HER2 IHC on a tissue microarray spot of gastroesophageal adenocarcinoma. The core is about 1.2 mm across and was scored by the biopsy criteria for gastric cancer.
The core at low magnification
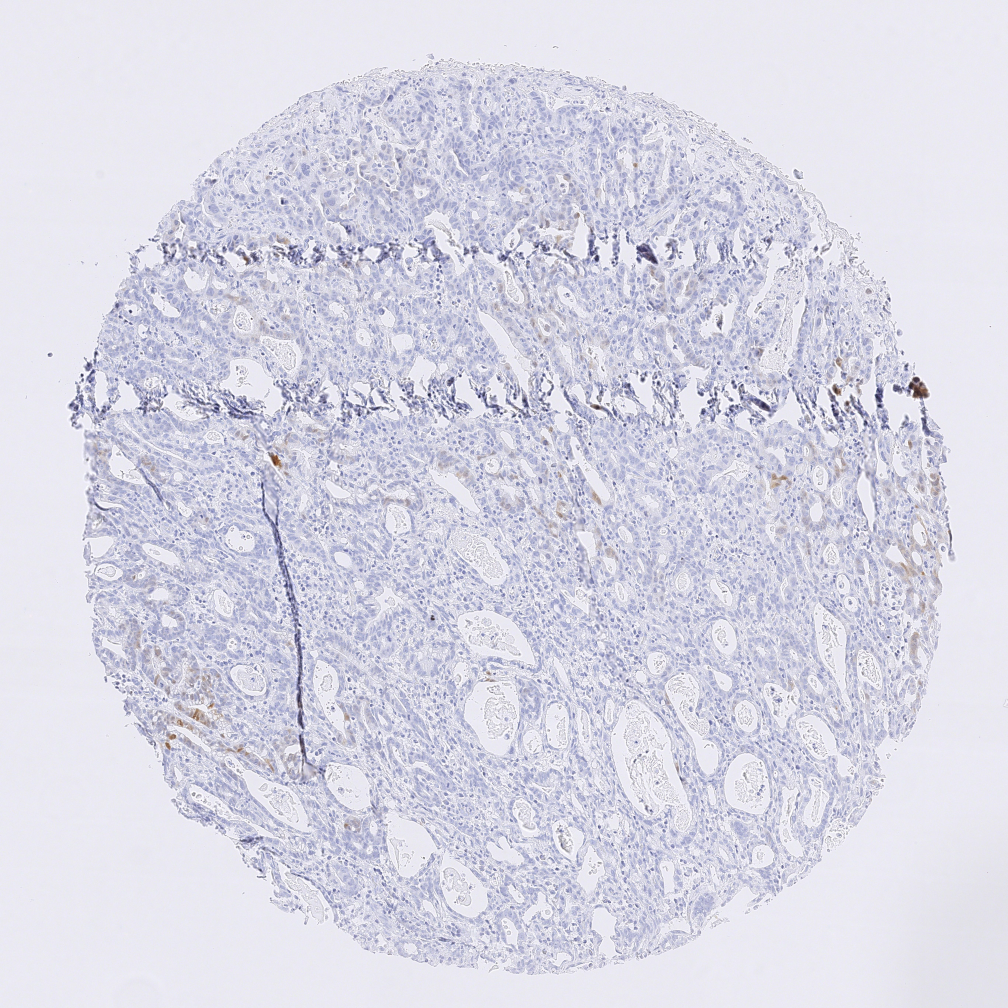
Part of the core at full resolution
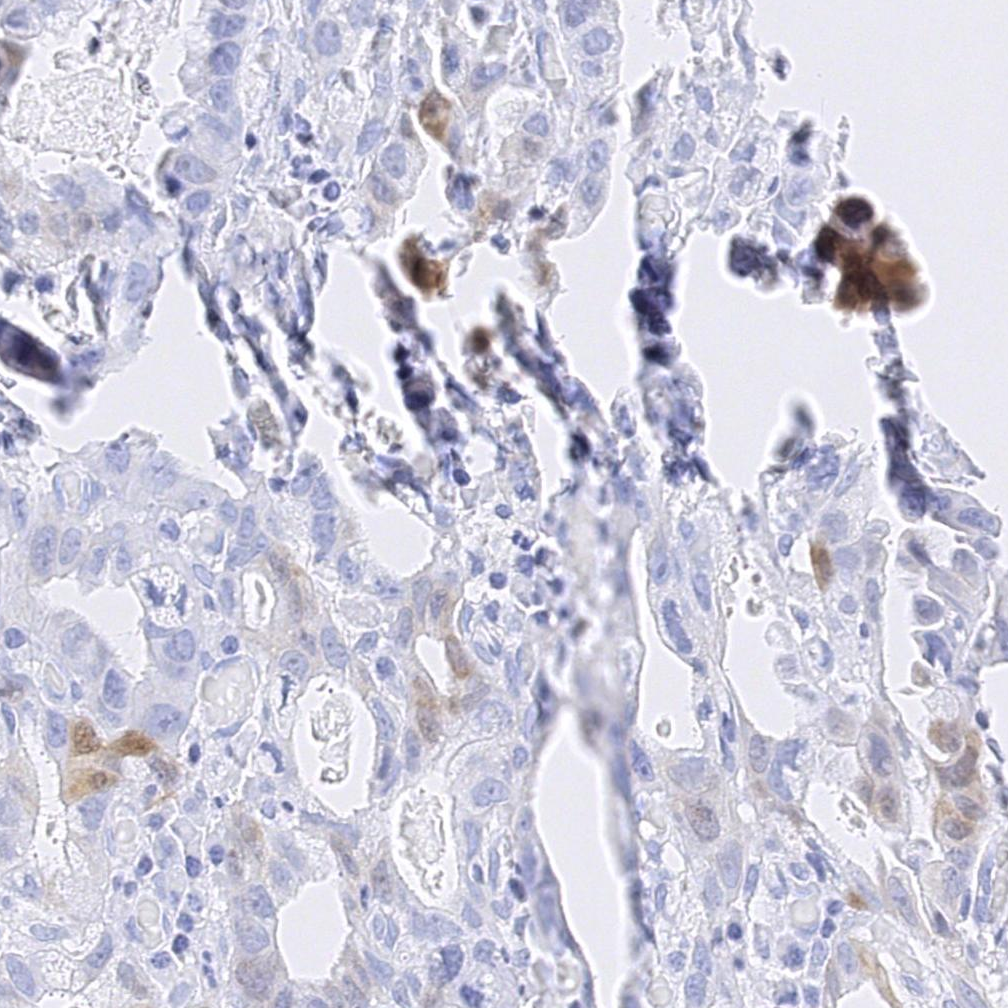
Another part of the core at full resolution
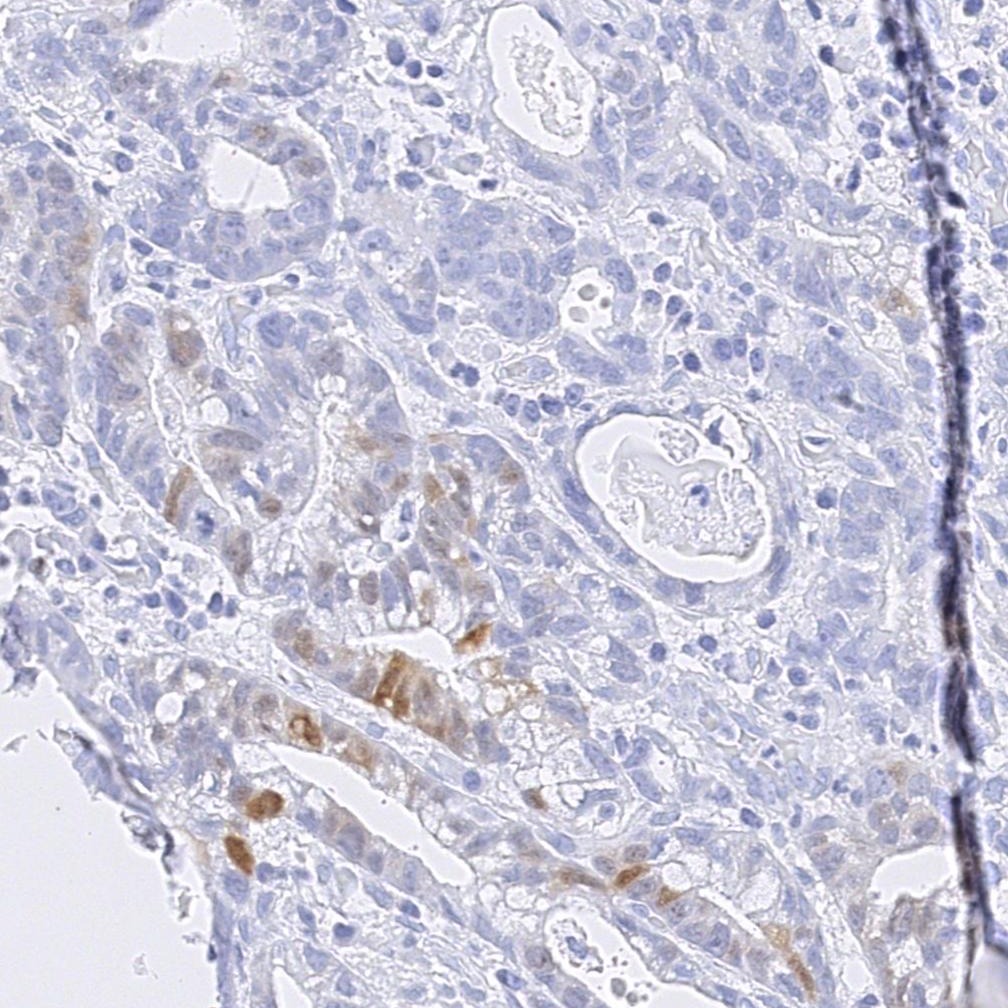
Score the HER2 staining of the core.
HER2 score: 1+ (negative).